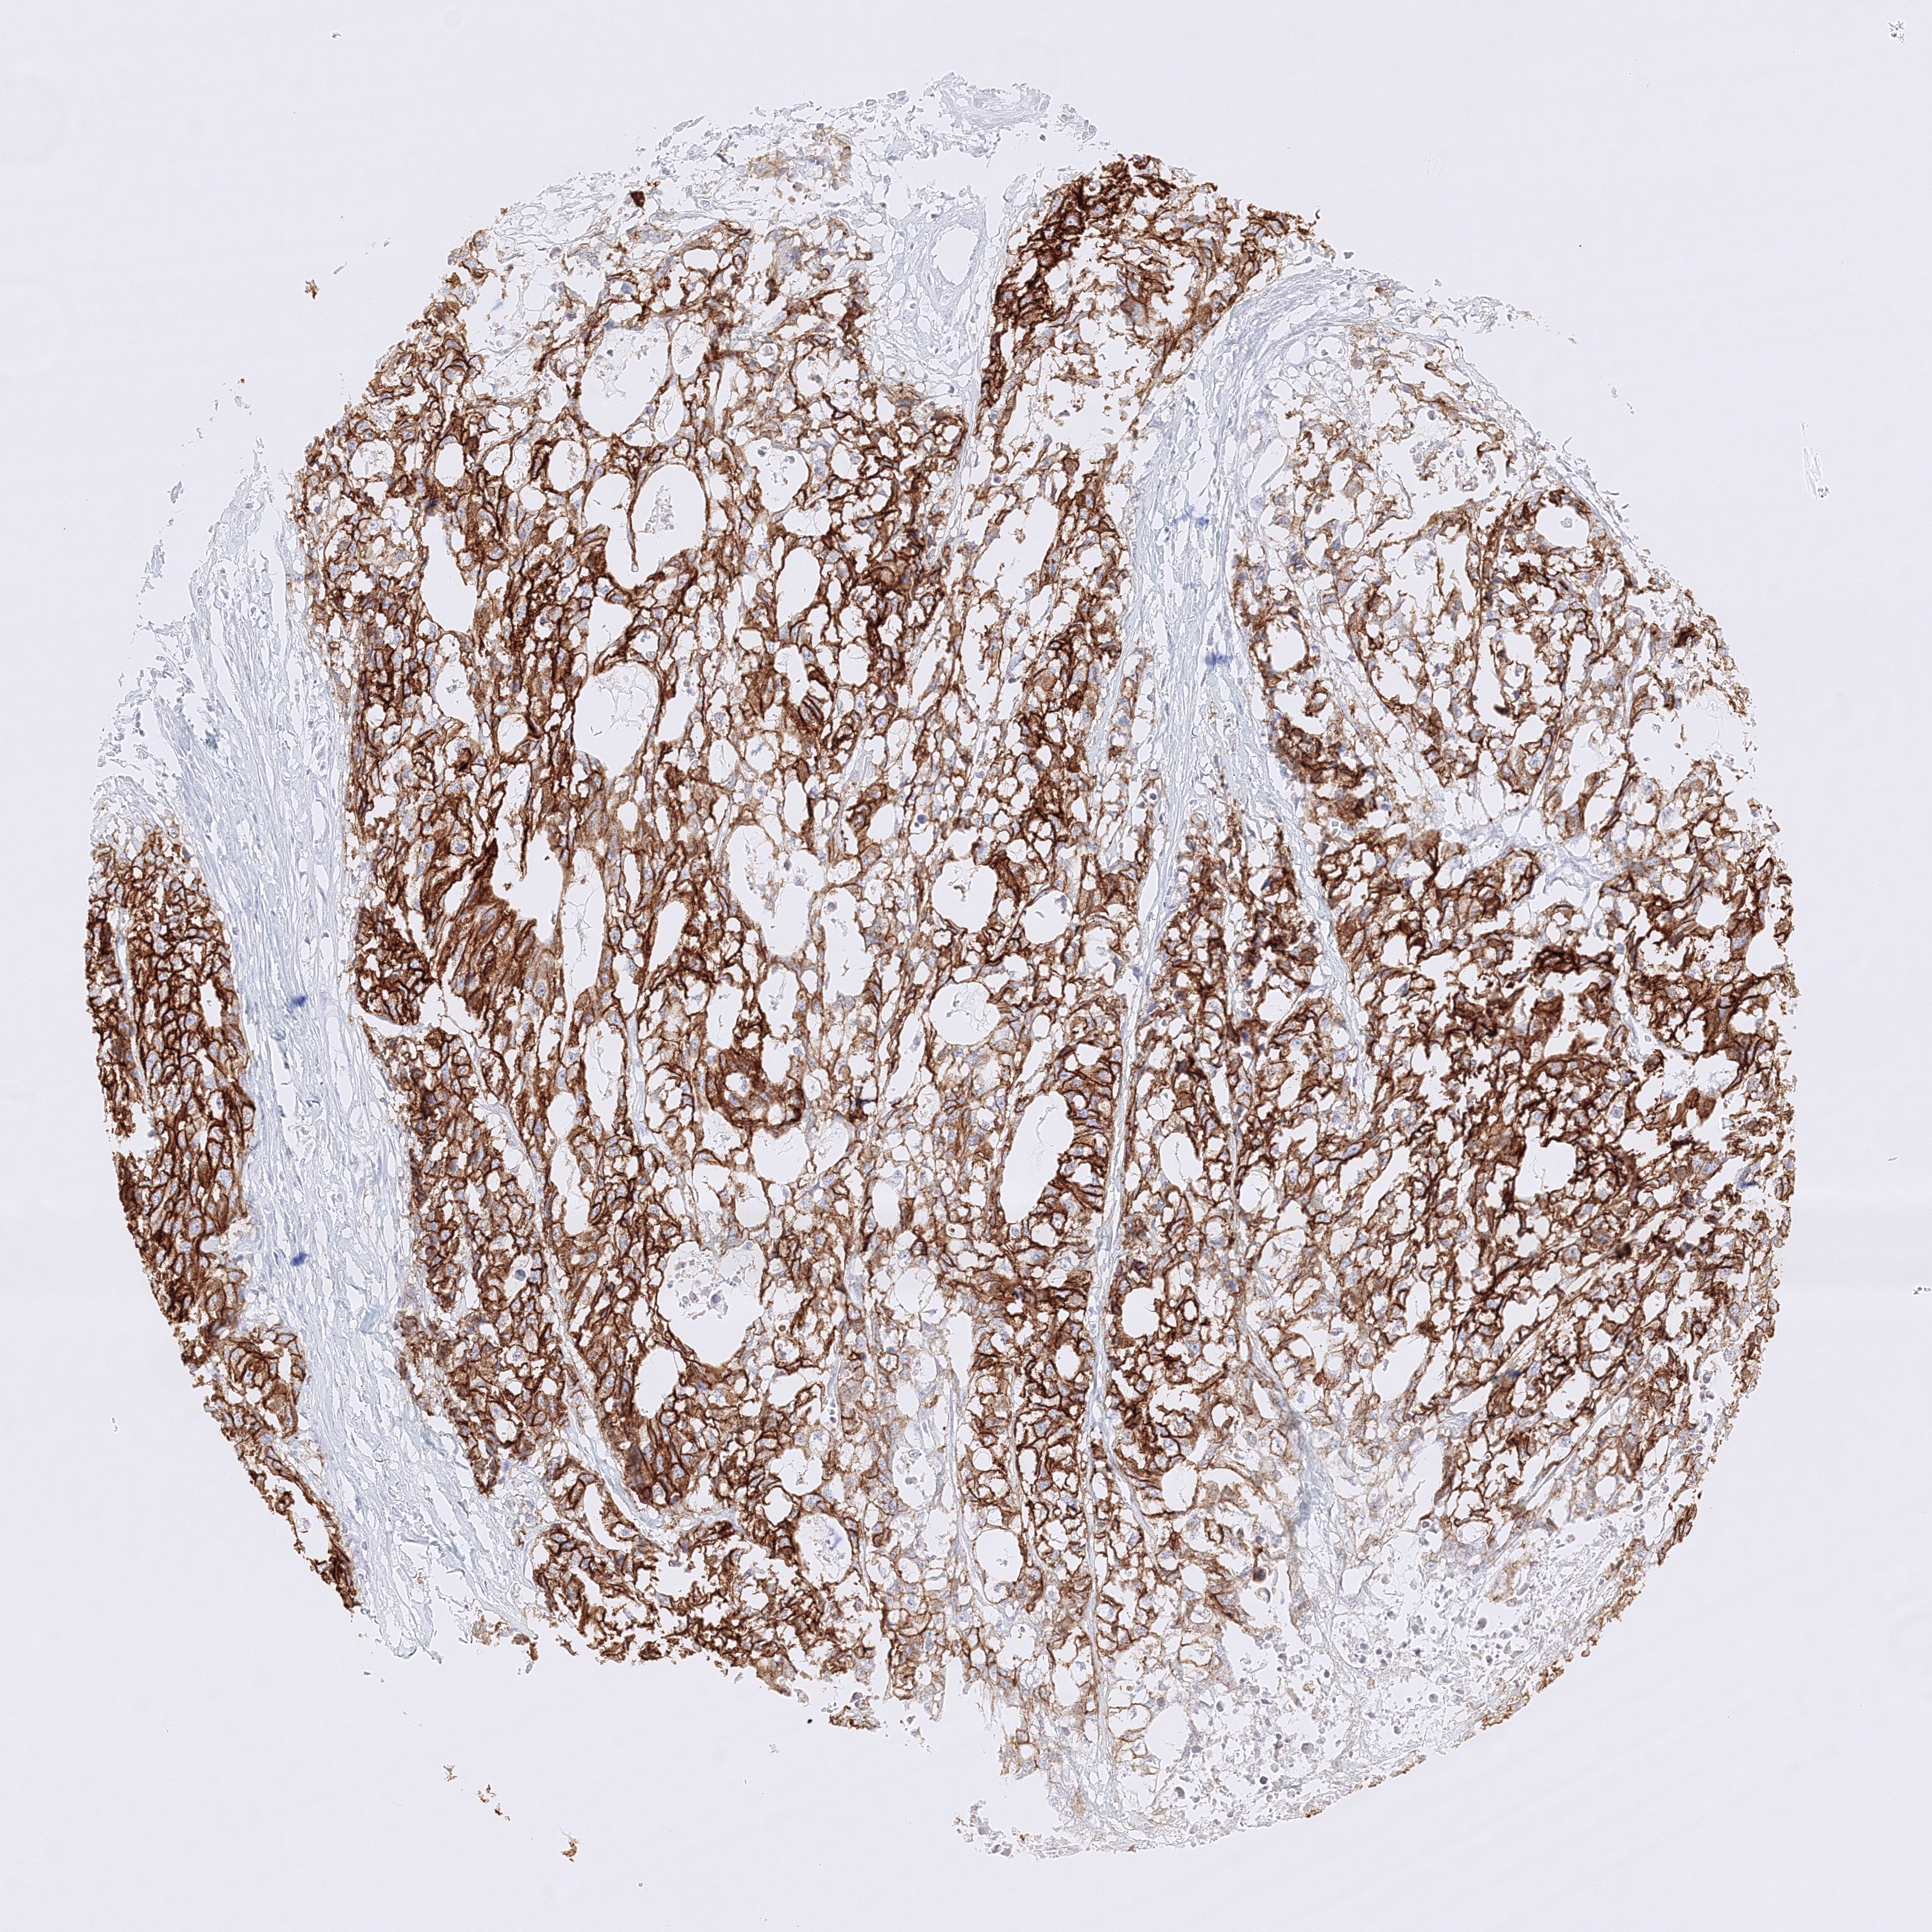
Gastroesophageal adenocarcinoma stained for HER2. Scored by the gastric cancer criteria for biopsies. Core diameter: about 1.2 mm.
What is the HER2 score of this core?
IHC score 3+, defined as strong complete, basolateral or lateral membrane staining in a group of at least 5 tumor cells. The result is positive.